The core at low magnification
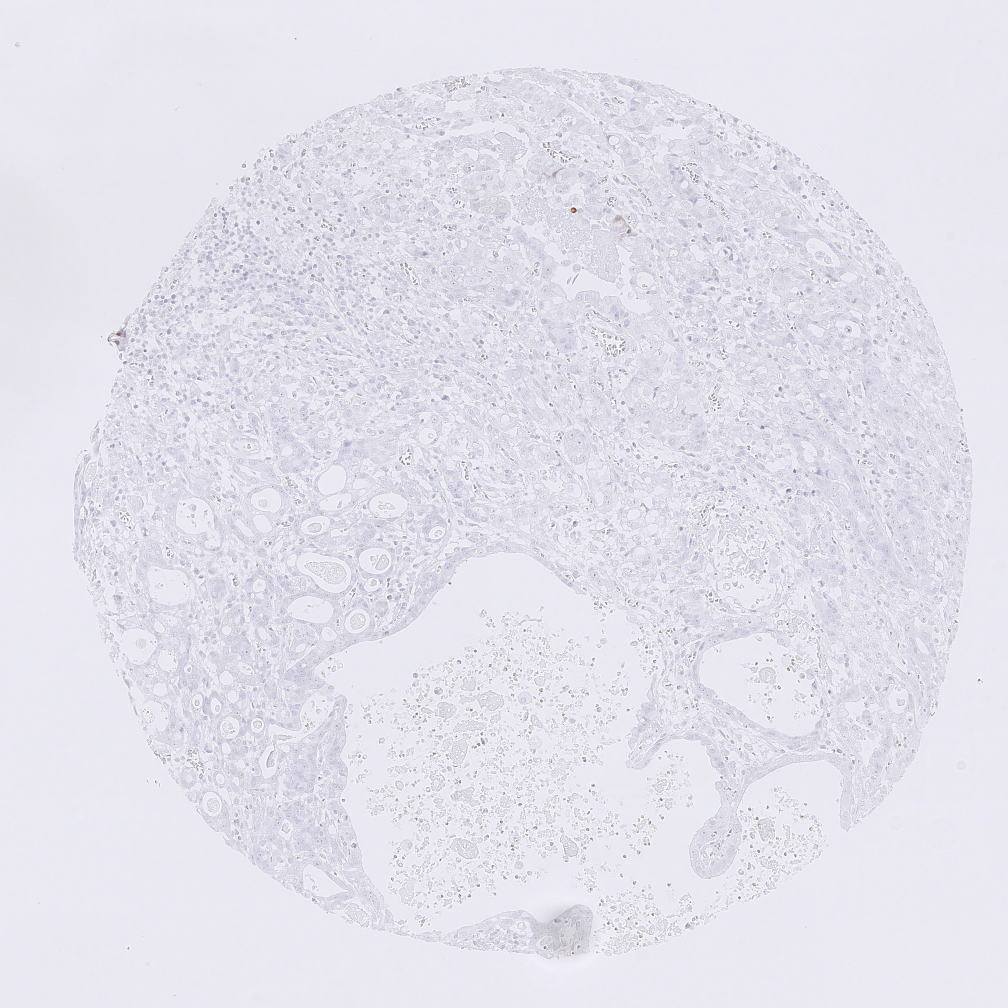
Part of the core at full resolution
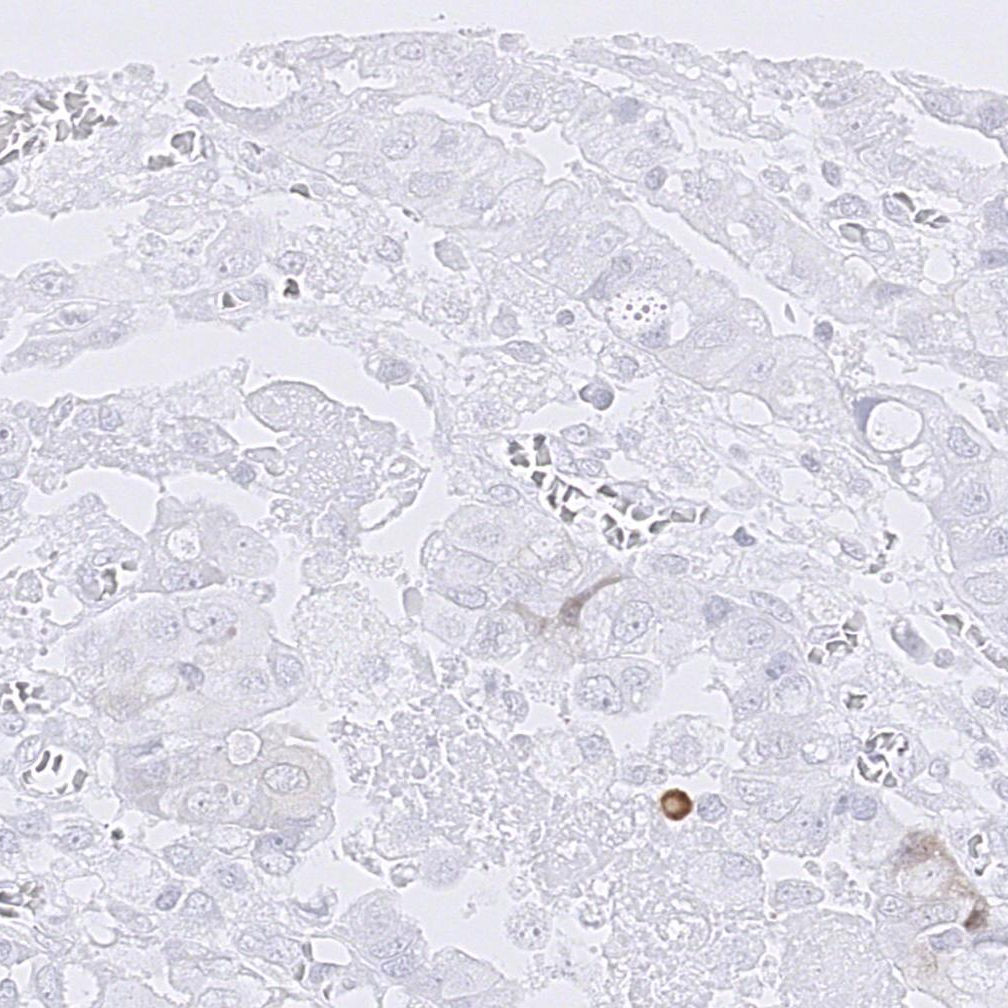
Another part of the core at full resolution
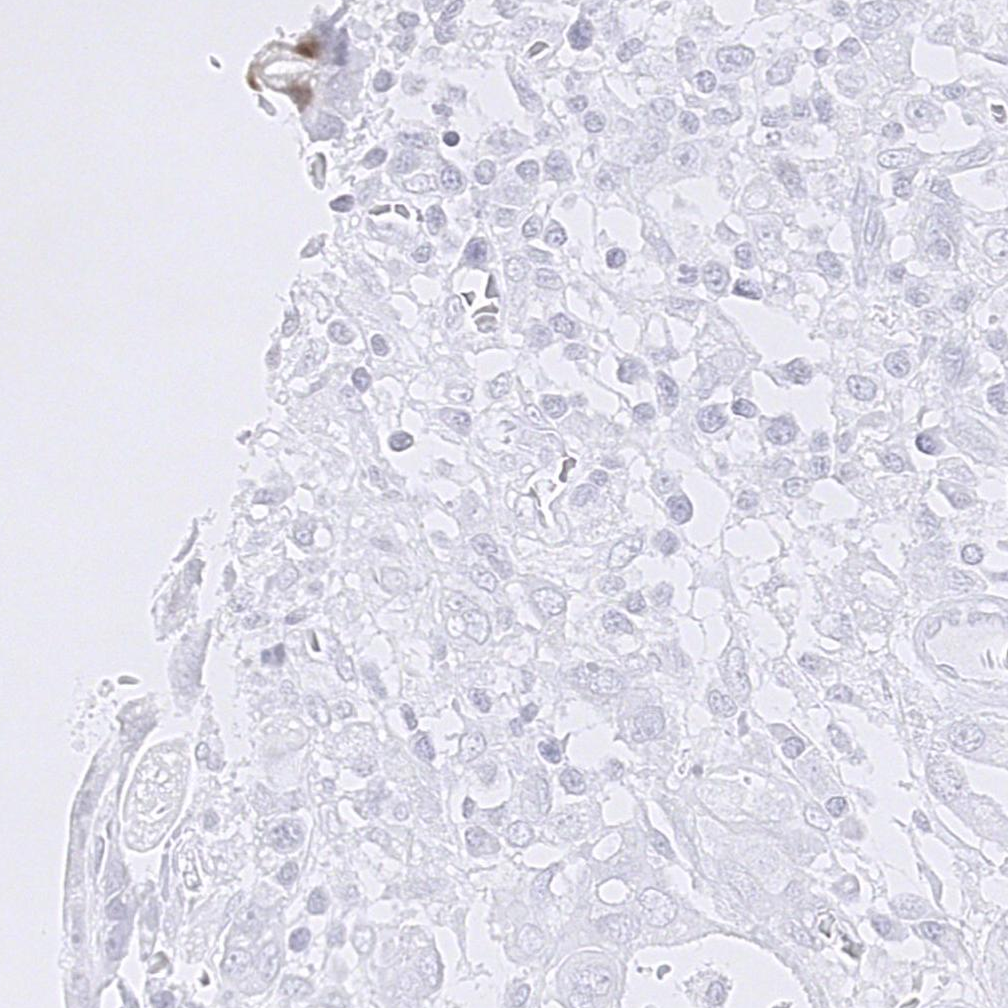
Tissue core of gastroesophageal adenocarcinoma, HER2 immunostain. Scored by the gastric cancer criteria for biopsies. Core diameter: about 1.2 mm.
IHC score 0, defined as no group of 5 or more tumor cells with membrane staining. The result is negative.